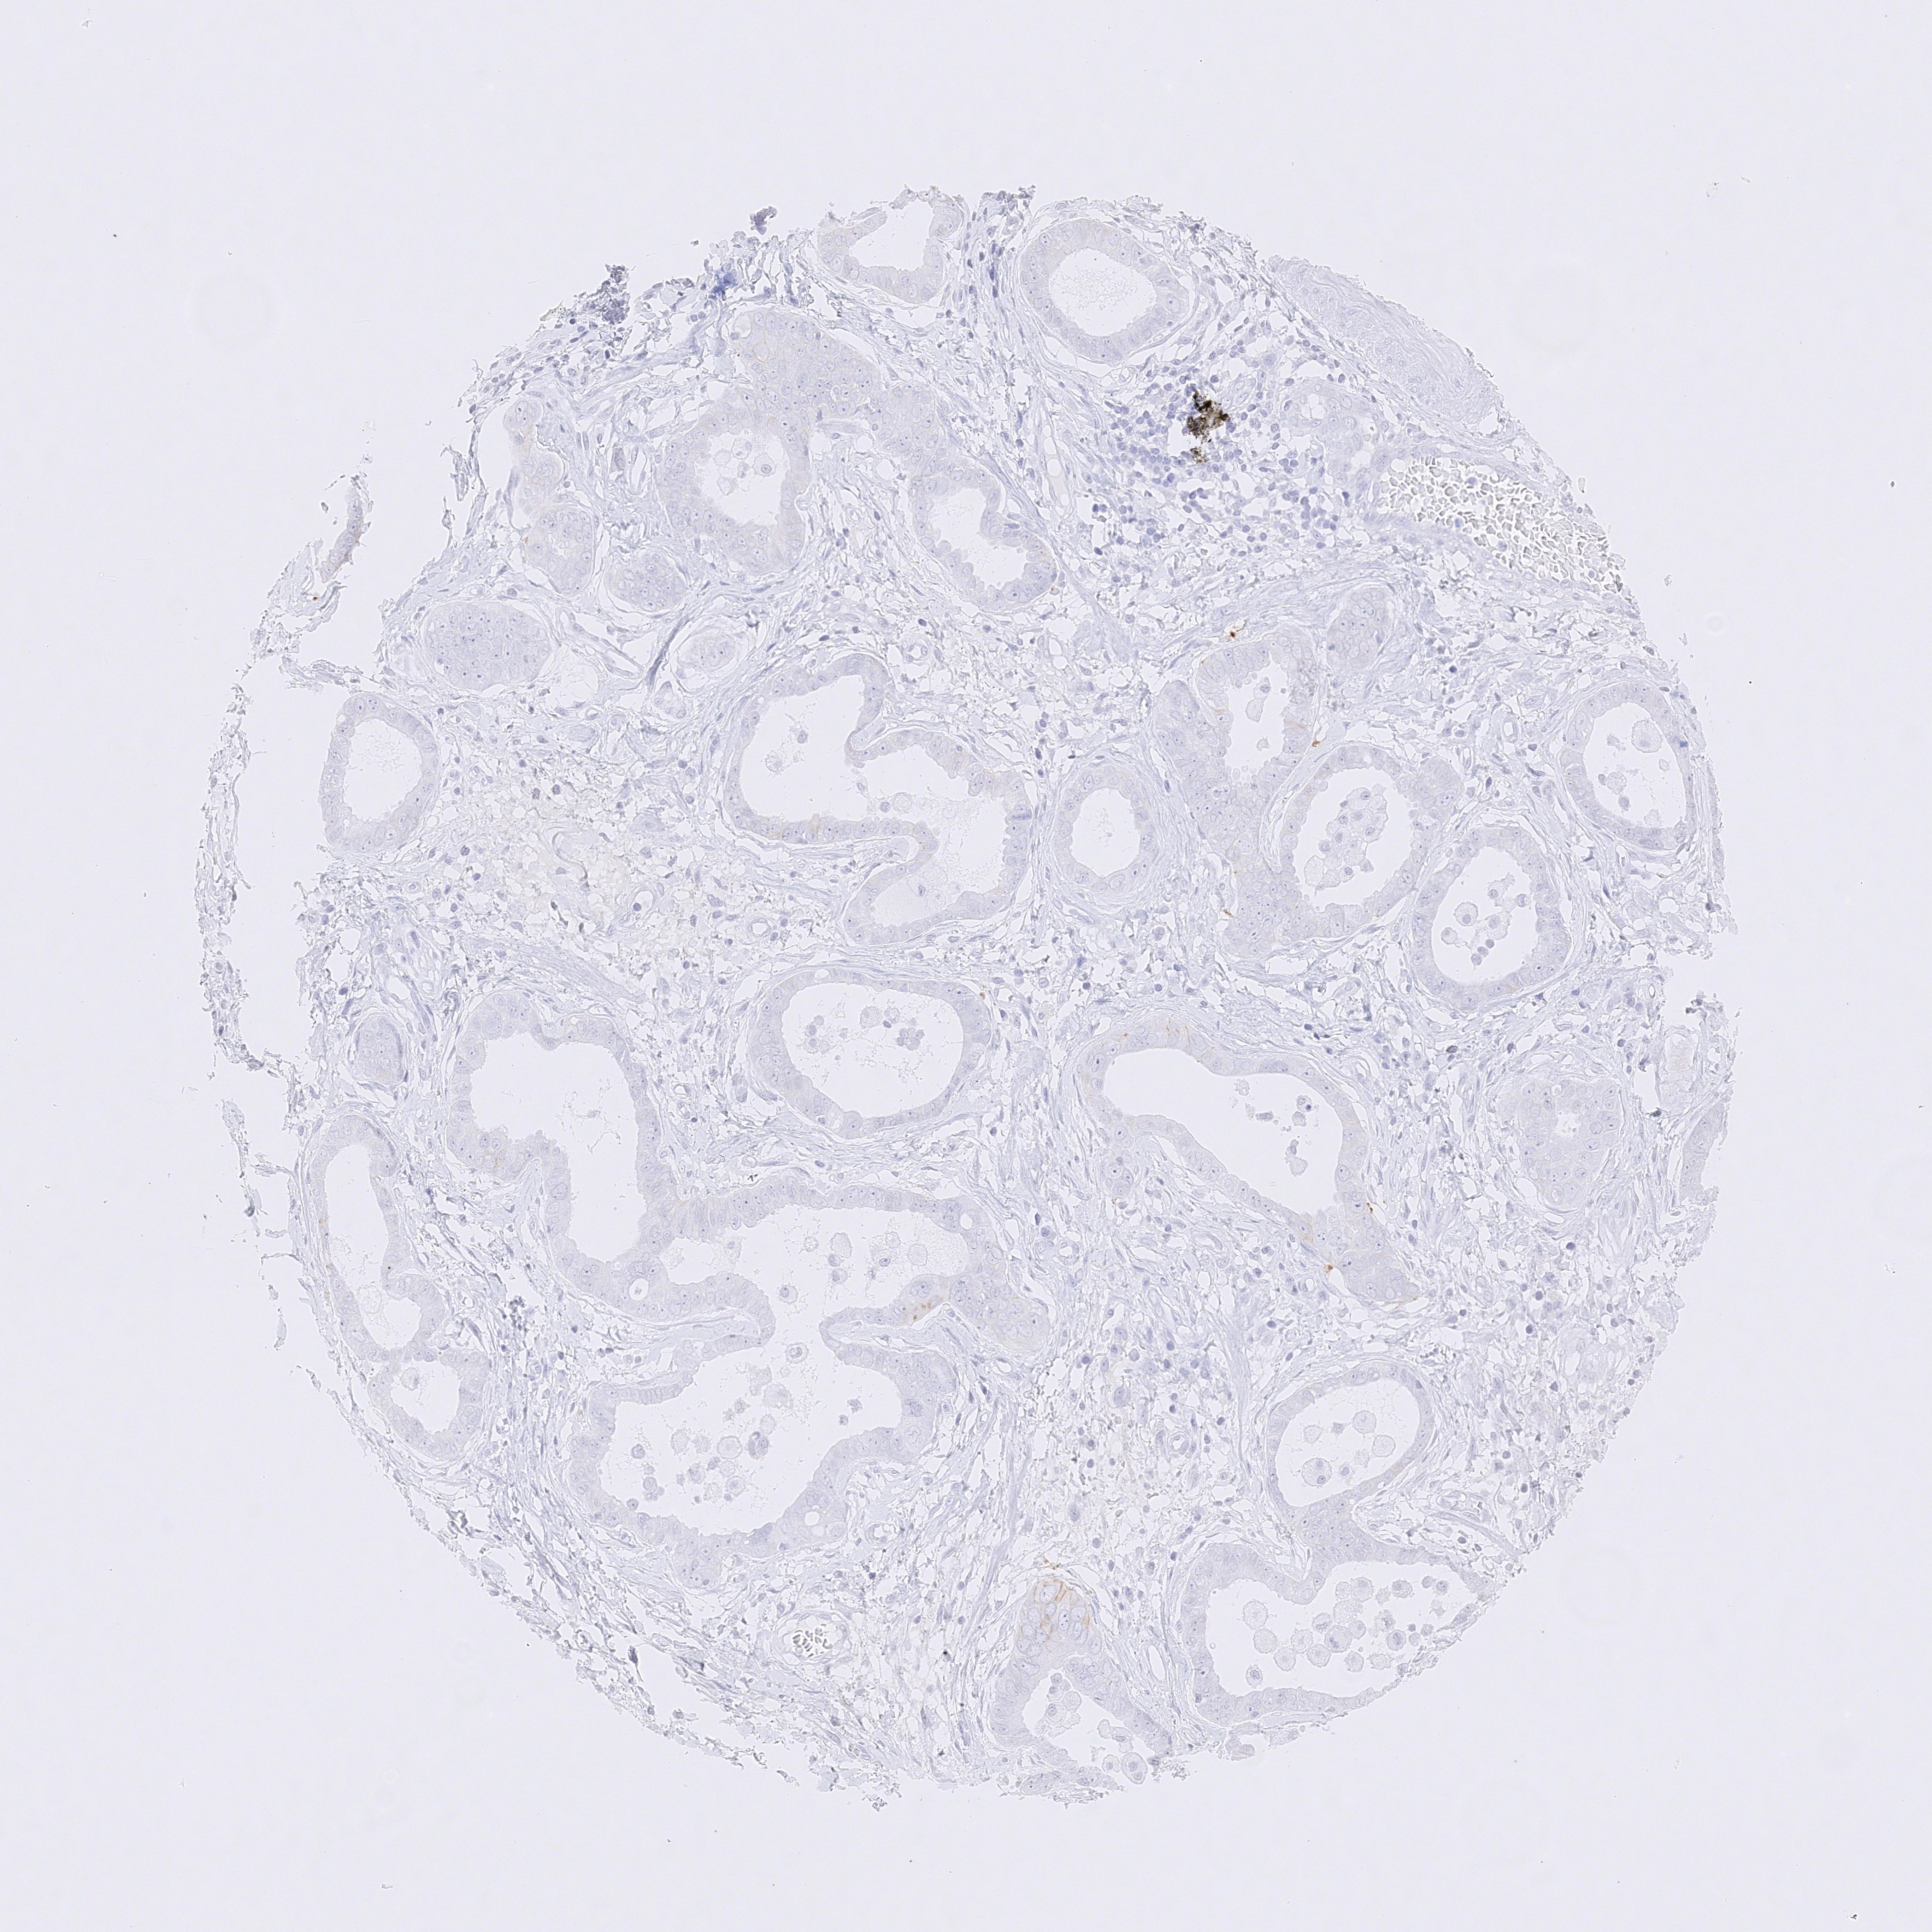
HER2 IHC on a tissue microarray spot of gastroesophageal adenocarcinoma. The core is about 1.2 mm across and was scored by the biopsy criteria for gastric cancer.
HER2 score 0, defined as no membrane staining, or staining in fewer than 5 tumor cells. The result is negative.